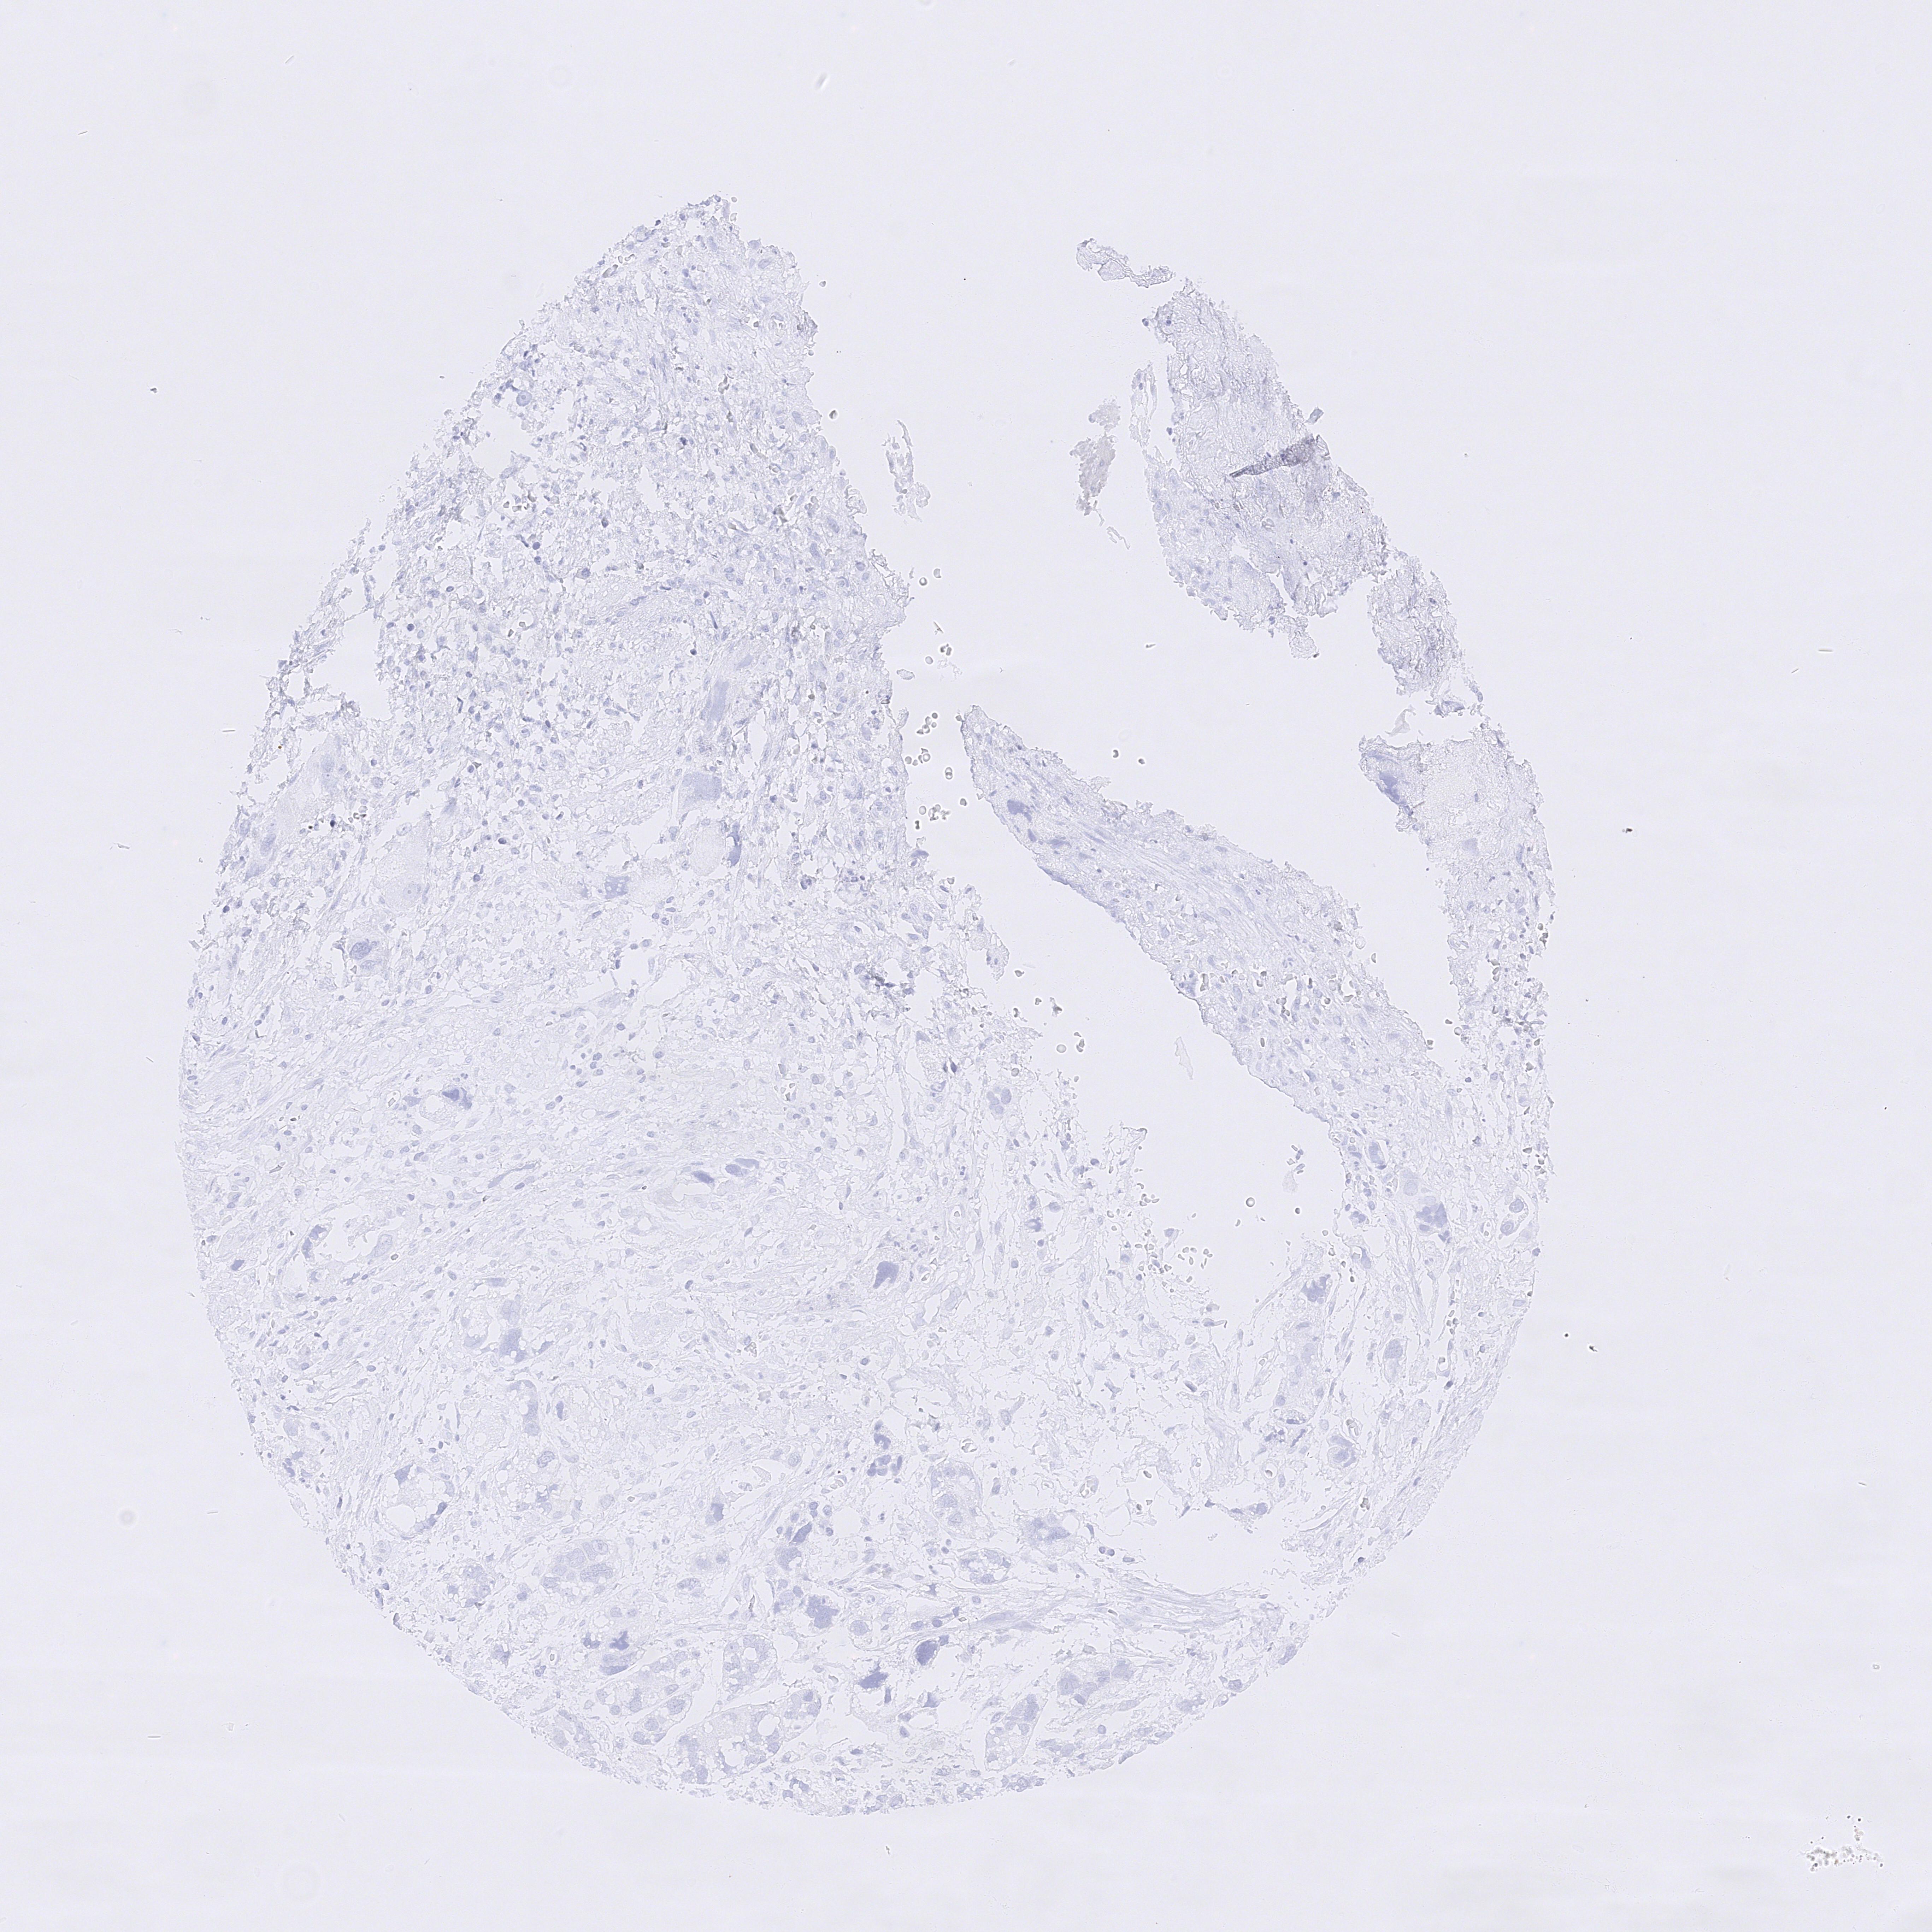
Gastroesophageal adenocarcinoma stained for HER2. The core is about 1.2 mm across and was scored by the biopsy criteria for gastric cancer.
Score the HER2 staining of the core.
Score 0, which is negative.